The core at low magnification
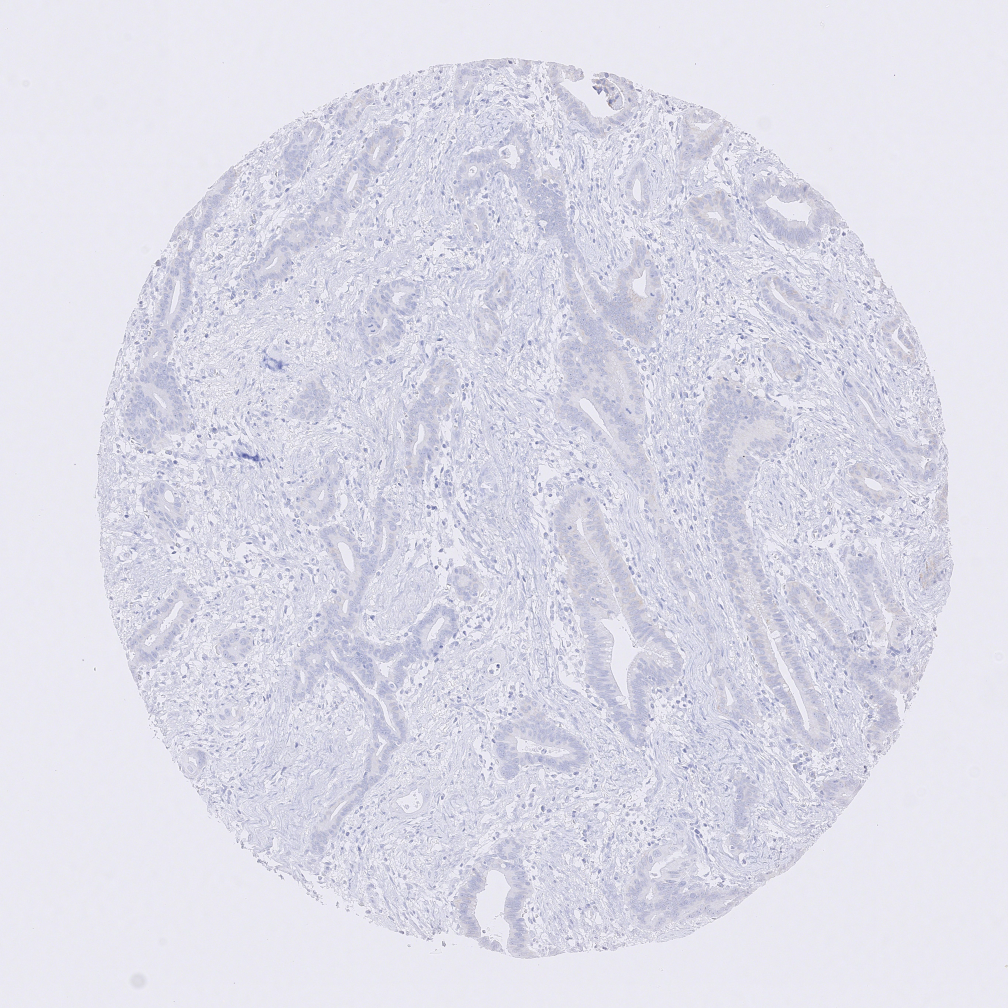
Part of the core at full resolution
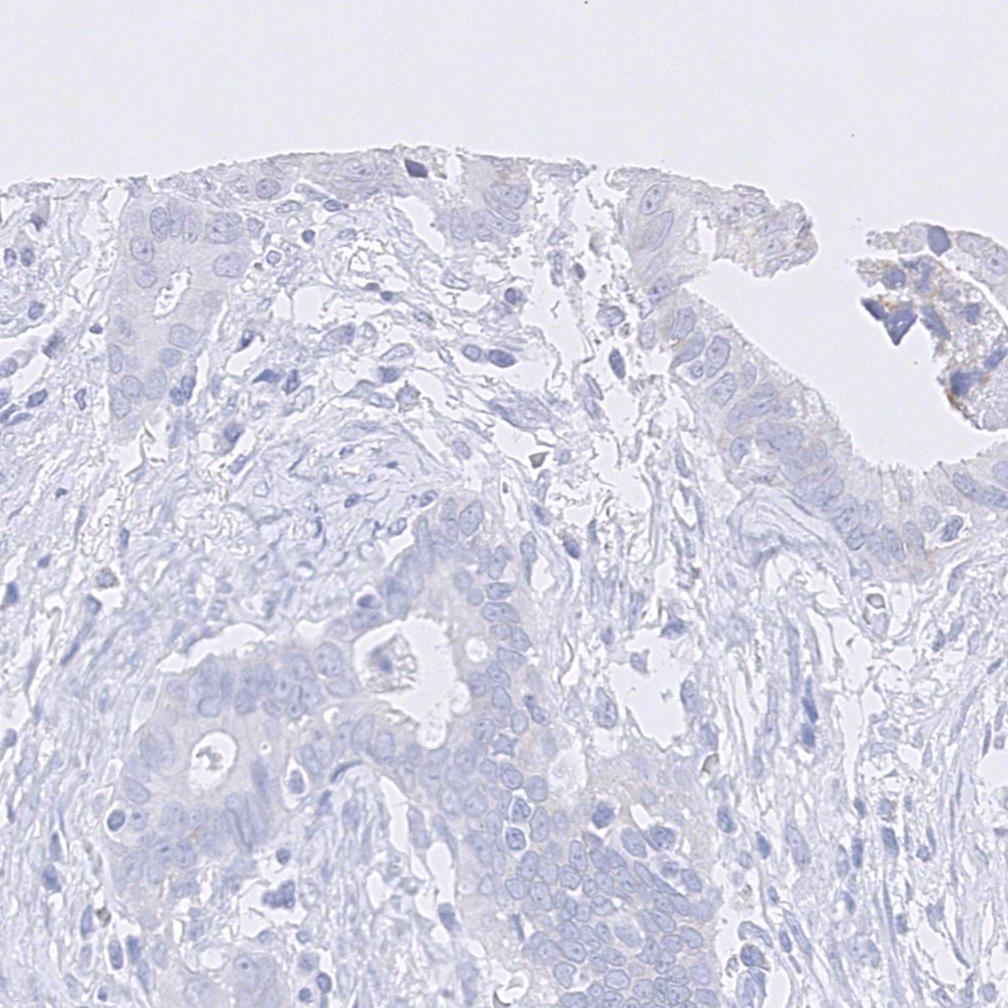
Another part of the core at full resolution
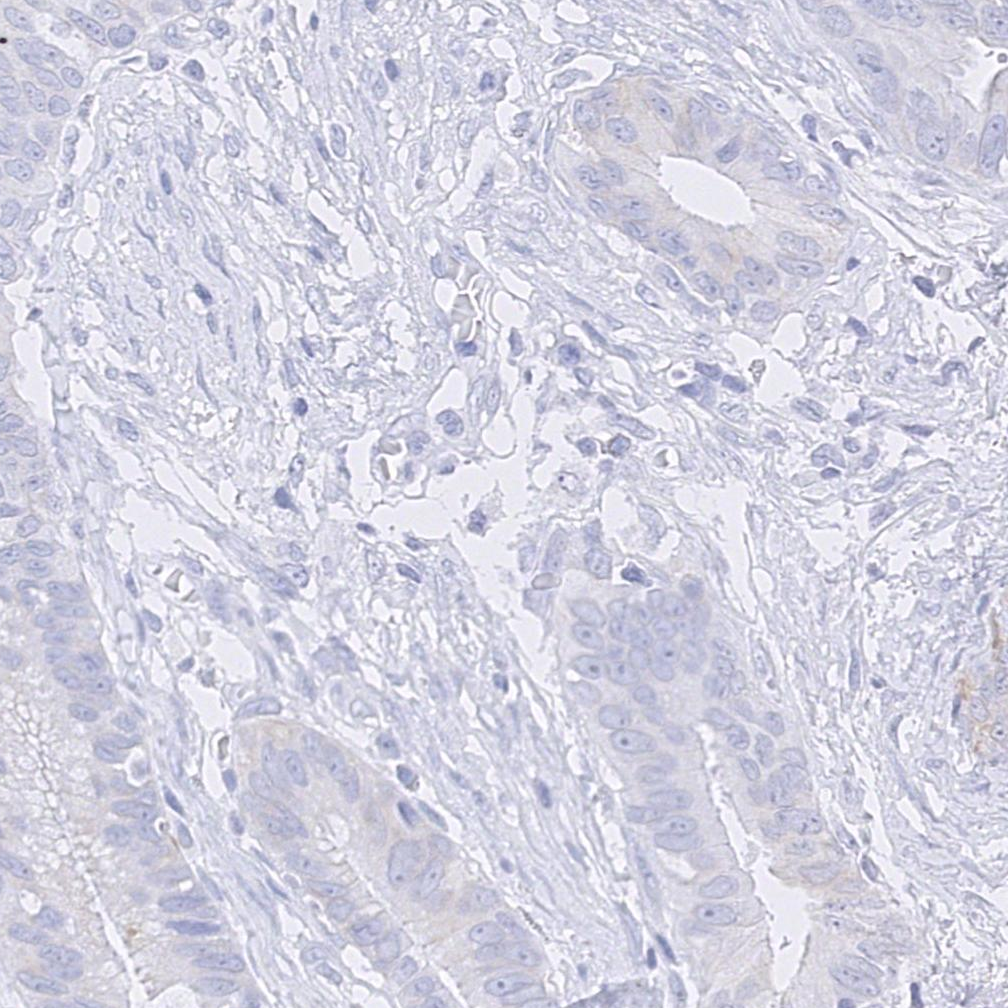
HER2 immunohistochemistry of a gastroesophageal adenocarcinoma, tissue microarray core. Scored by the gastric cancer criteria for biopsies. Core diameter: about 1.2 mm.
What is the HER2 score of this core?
IHC score 0, defined as no group of 5 or more tumor cells with membrane staining. The result is negative.